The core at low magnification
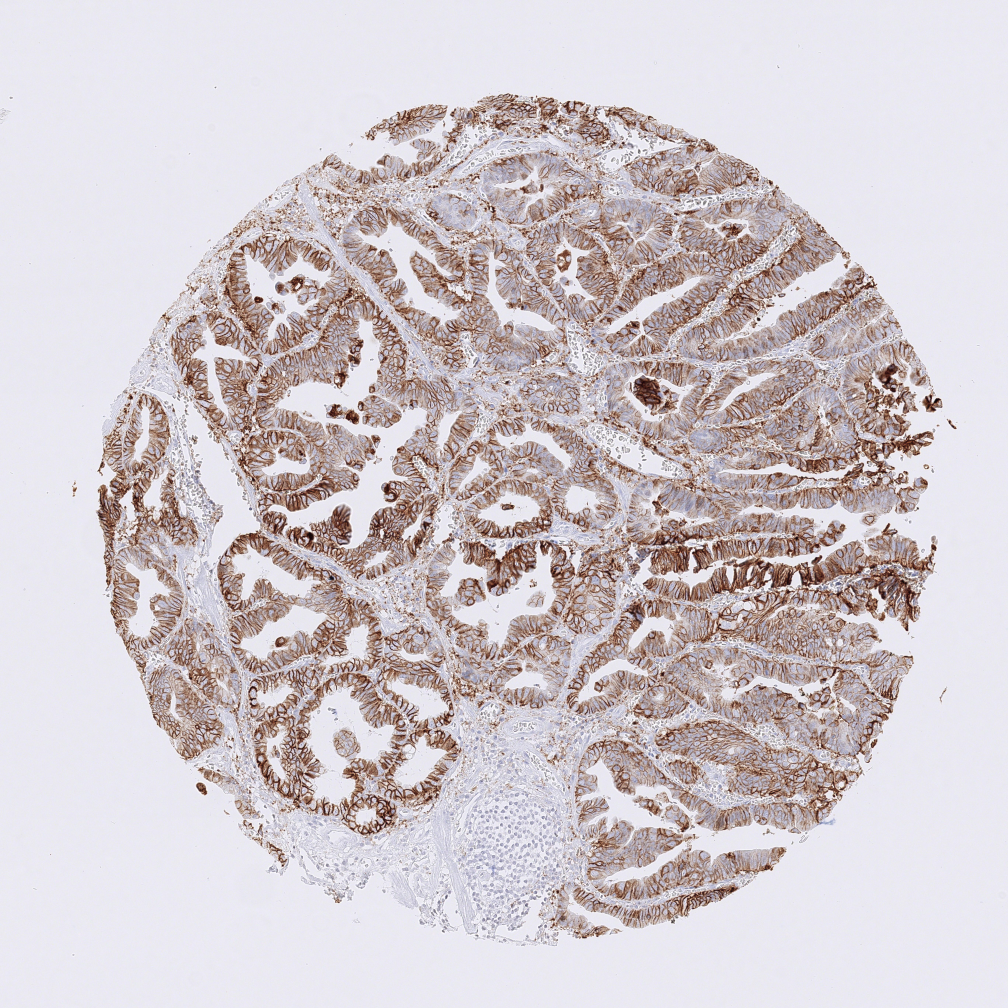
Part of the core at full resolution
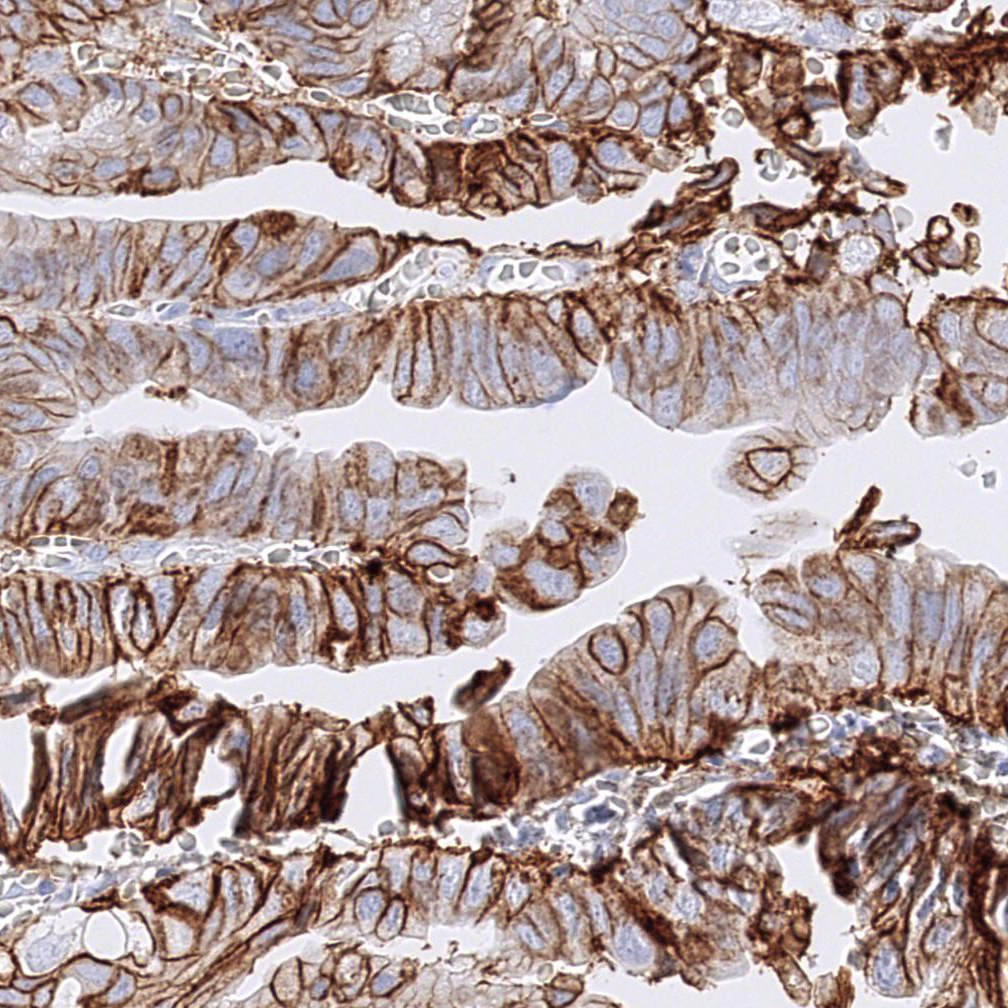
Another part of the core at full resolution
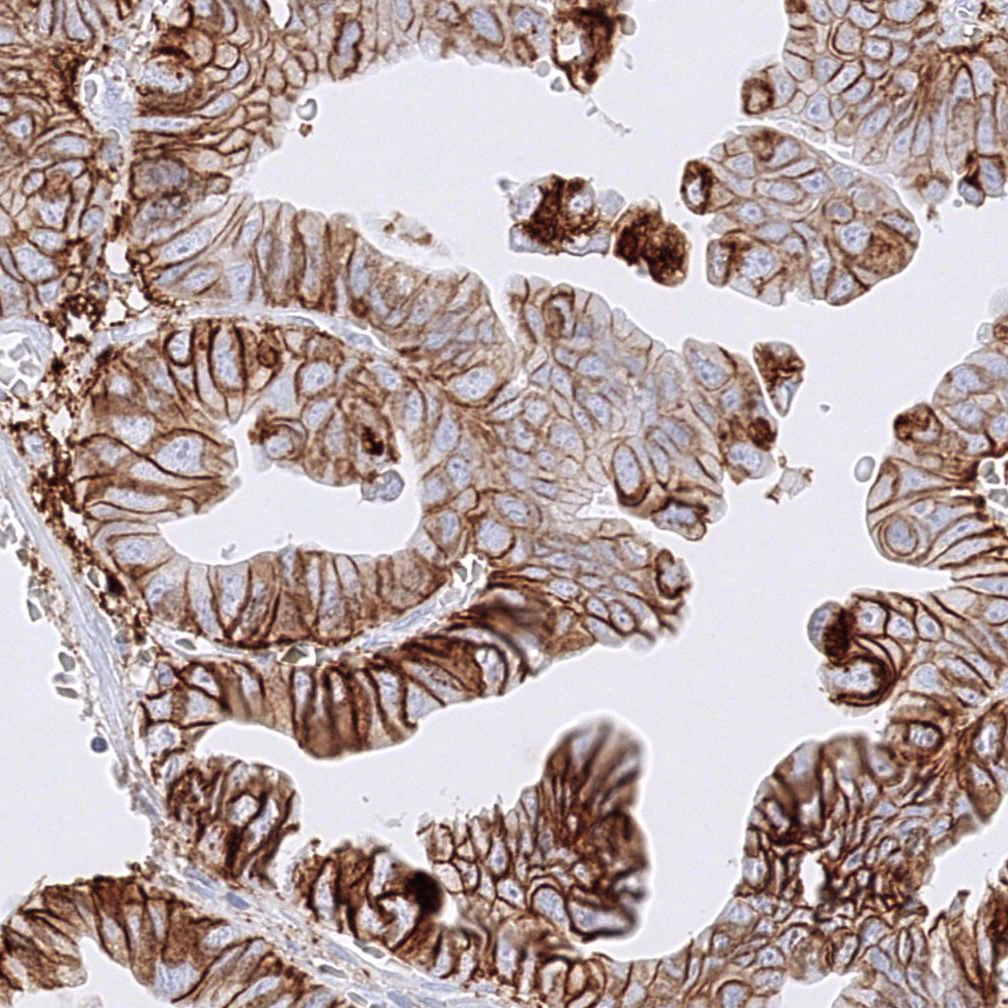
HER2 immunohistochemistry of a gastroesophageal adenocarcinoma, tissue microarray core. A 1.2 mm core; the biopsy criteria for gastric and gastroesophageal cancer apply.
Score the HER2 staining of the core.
HER2 IHC score 3+, defined as strong complete, basolateral or lateral membrane staining in a group of at least 5 tumor cells. The result is positive.